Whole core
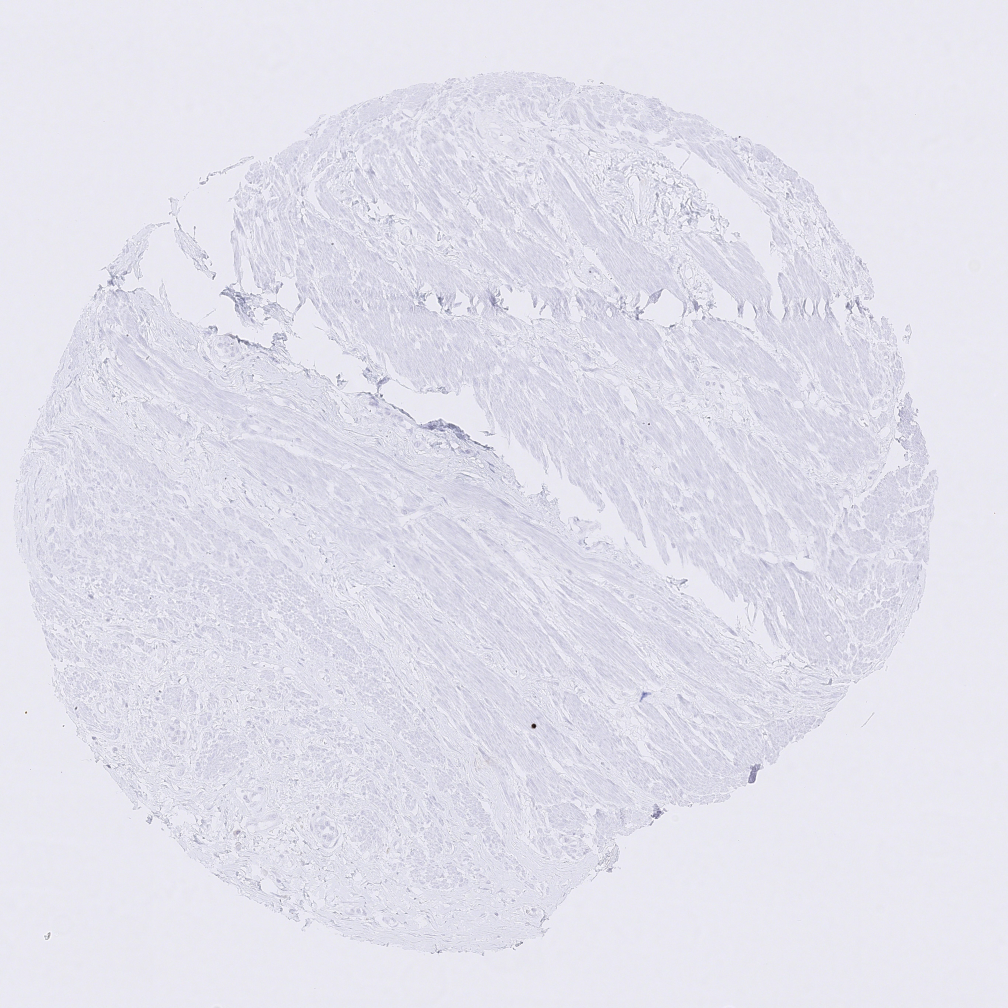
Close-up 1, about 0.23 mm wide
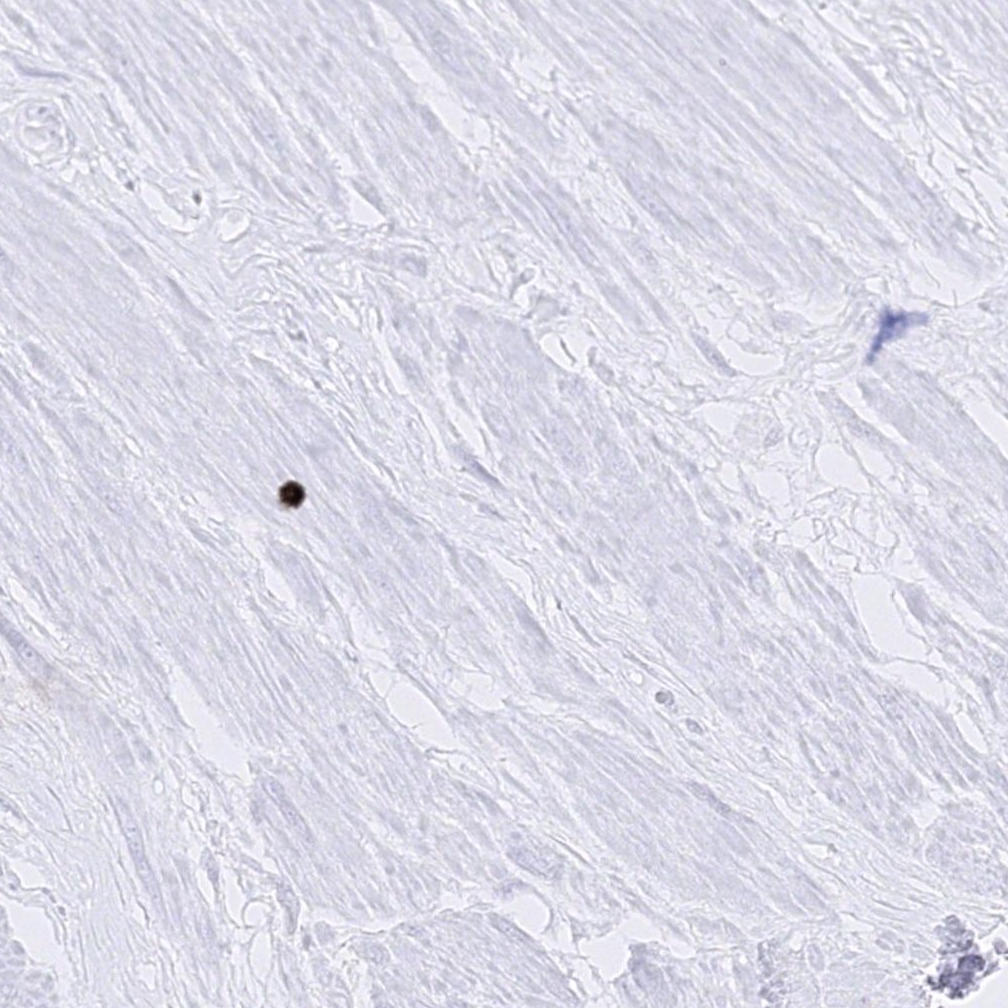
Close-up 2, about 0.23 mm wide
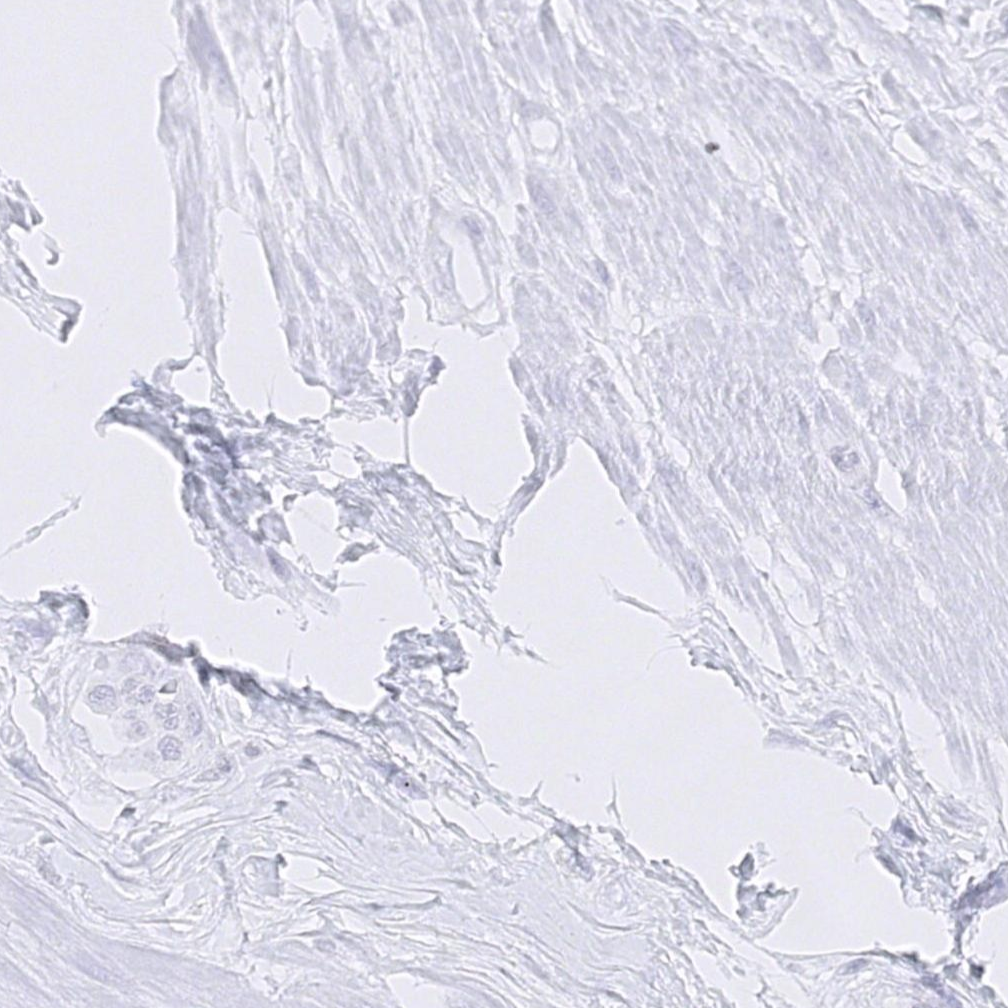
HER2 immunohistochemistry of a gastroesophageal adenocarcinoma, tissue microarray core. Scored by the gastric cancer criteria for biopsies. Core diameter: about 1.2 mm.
HER2 IHC score: 0, negative. This score means no group of 5 or more tumor cells with membrane staining.